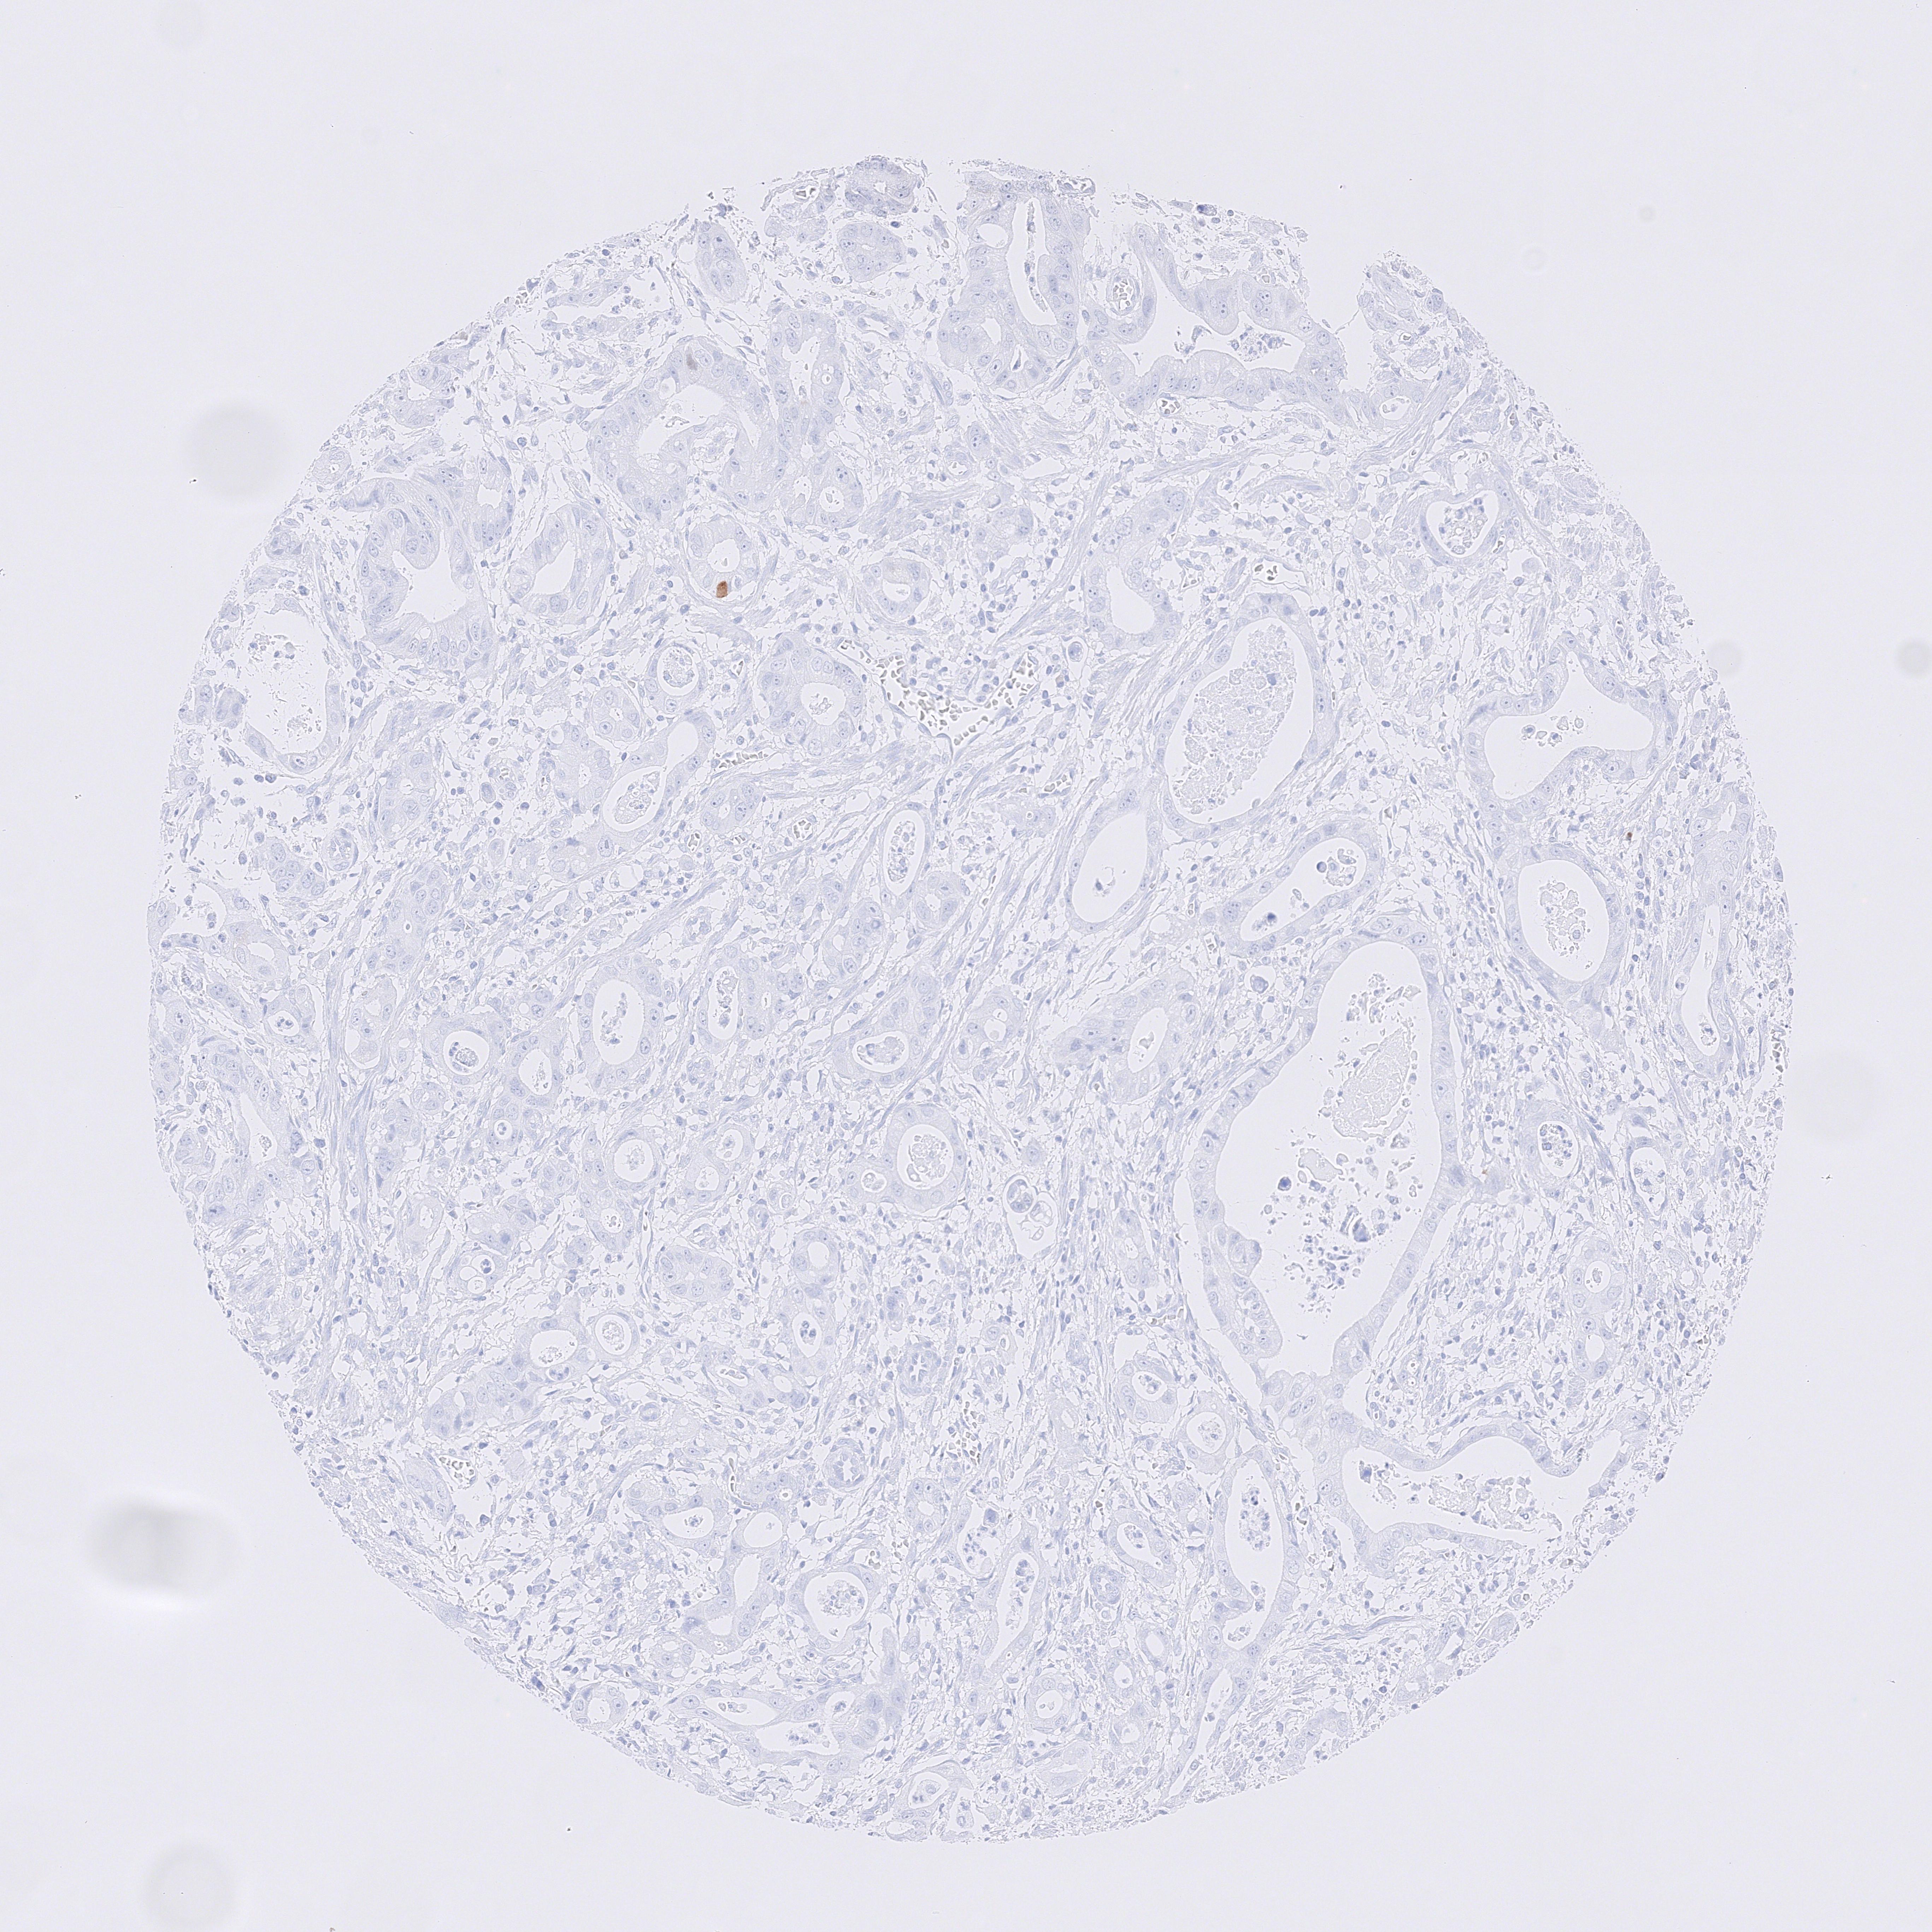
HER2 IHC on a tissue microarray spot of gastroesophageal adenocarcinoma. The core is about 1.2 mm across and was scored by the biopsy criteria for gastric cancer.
HER2 score 0, defined as no group of 5 or more tumor cells with membrane staining. The result is negative.